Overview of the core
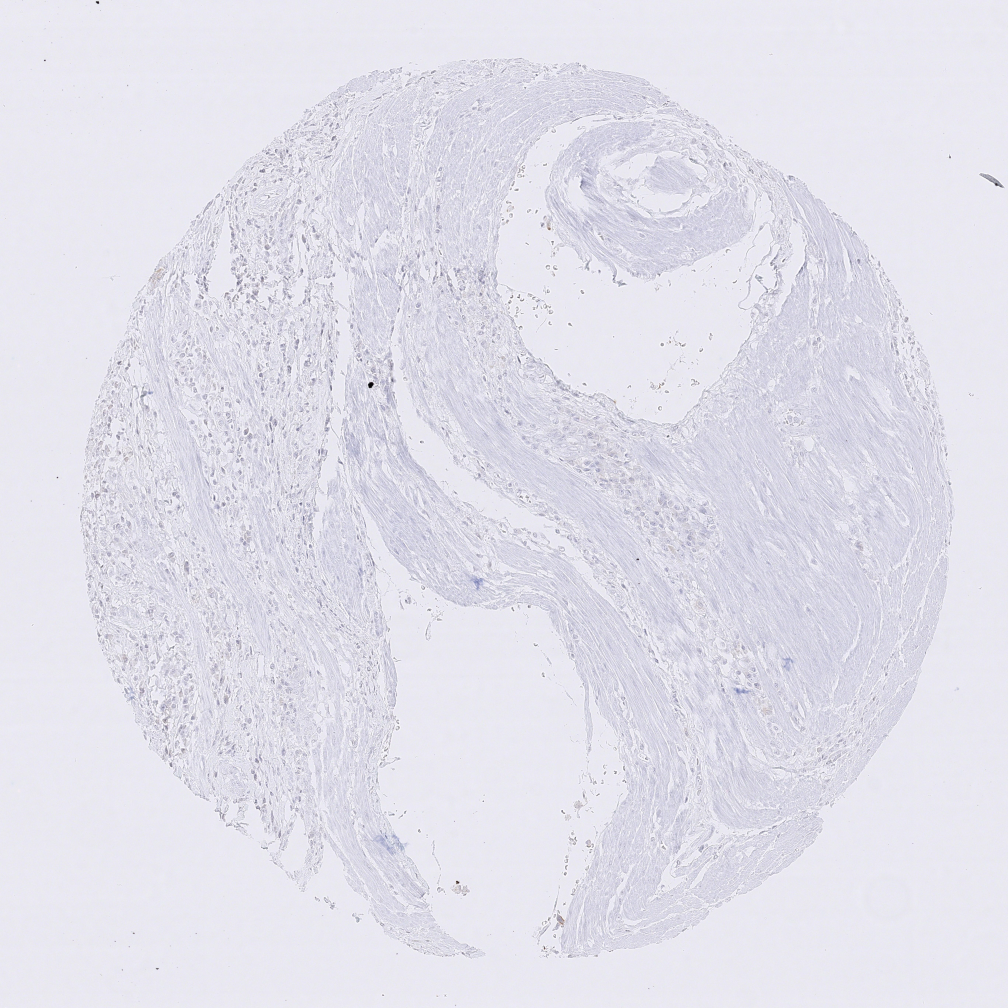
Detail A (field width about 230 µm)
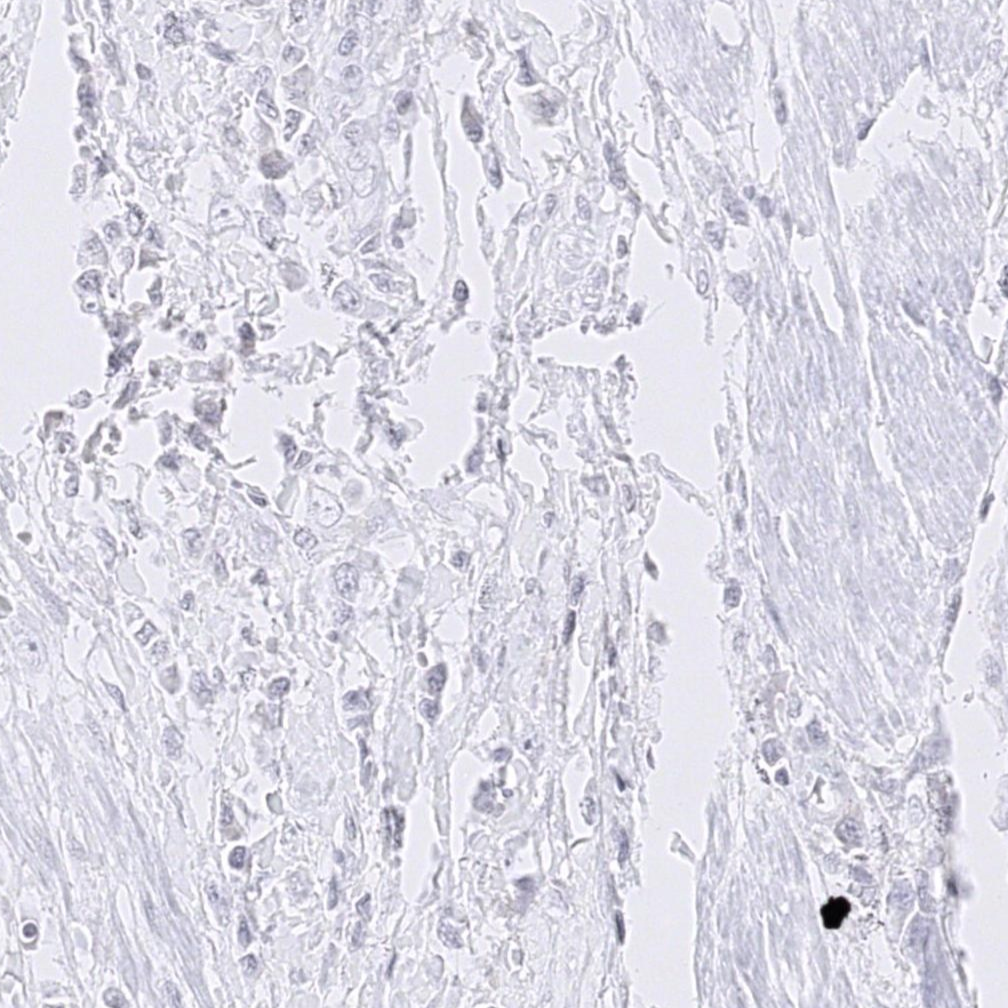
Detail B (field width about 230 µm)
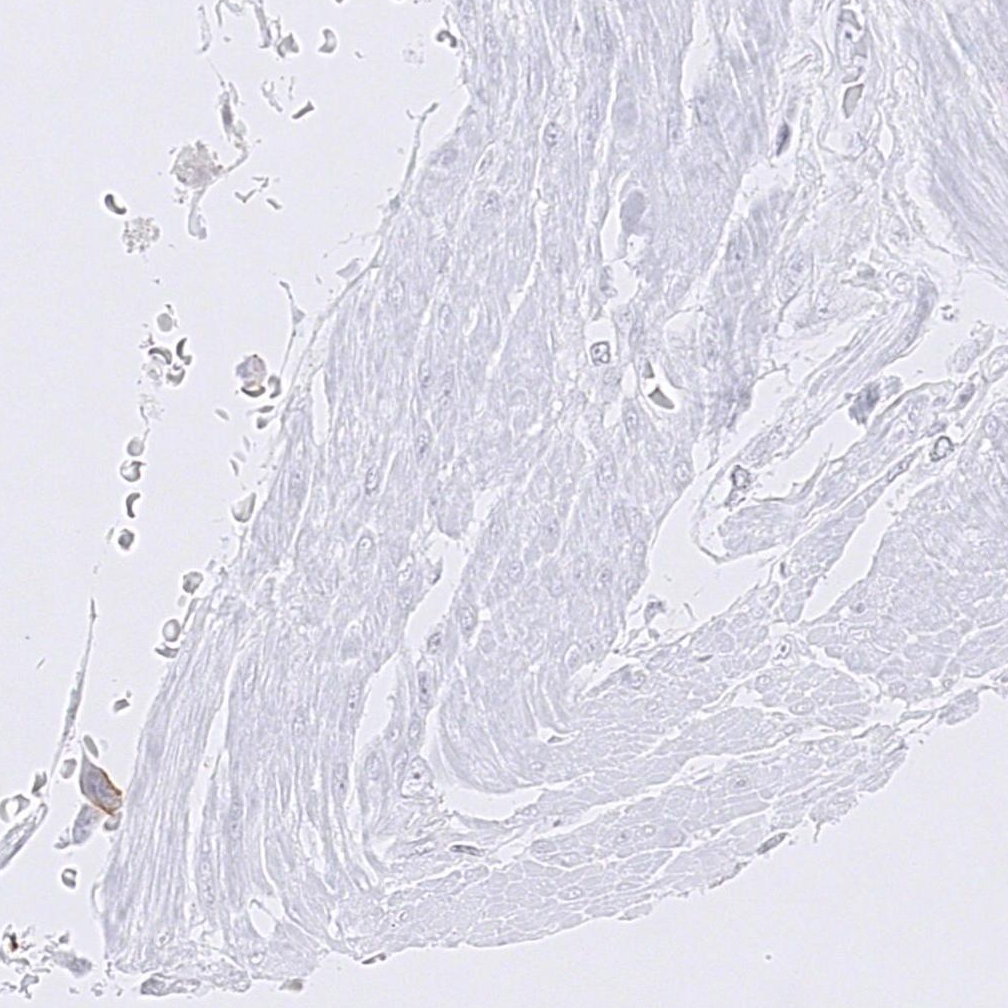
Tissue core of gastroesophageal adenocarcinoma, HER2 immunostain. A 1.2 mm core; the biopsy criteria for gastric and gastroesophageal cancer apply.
HER2 score 0, defined as no membrane staining, or staining in fewer than 5 tumor cells. The result is negative.